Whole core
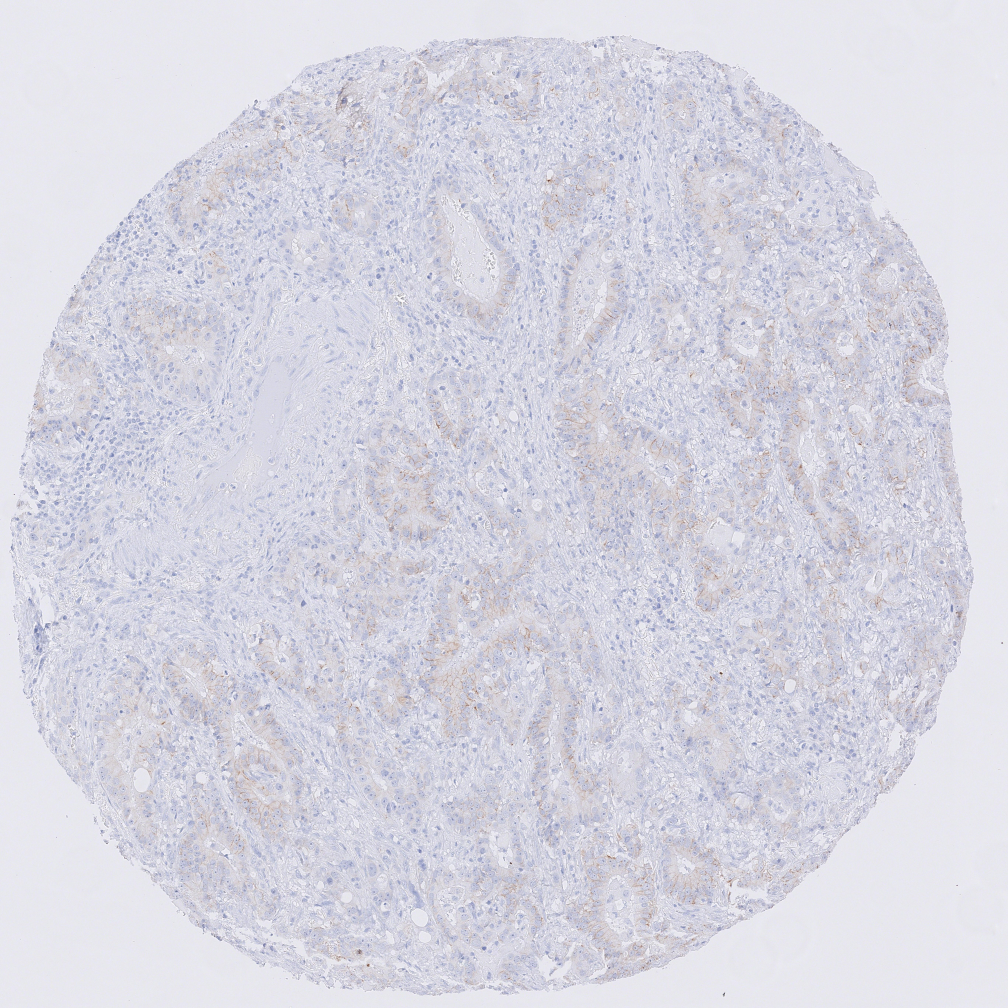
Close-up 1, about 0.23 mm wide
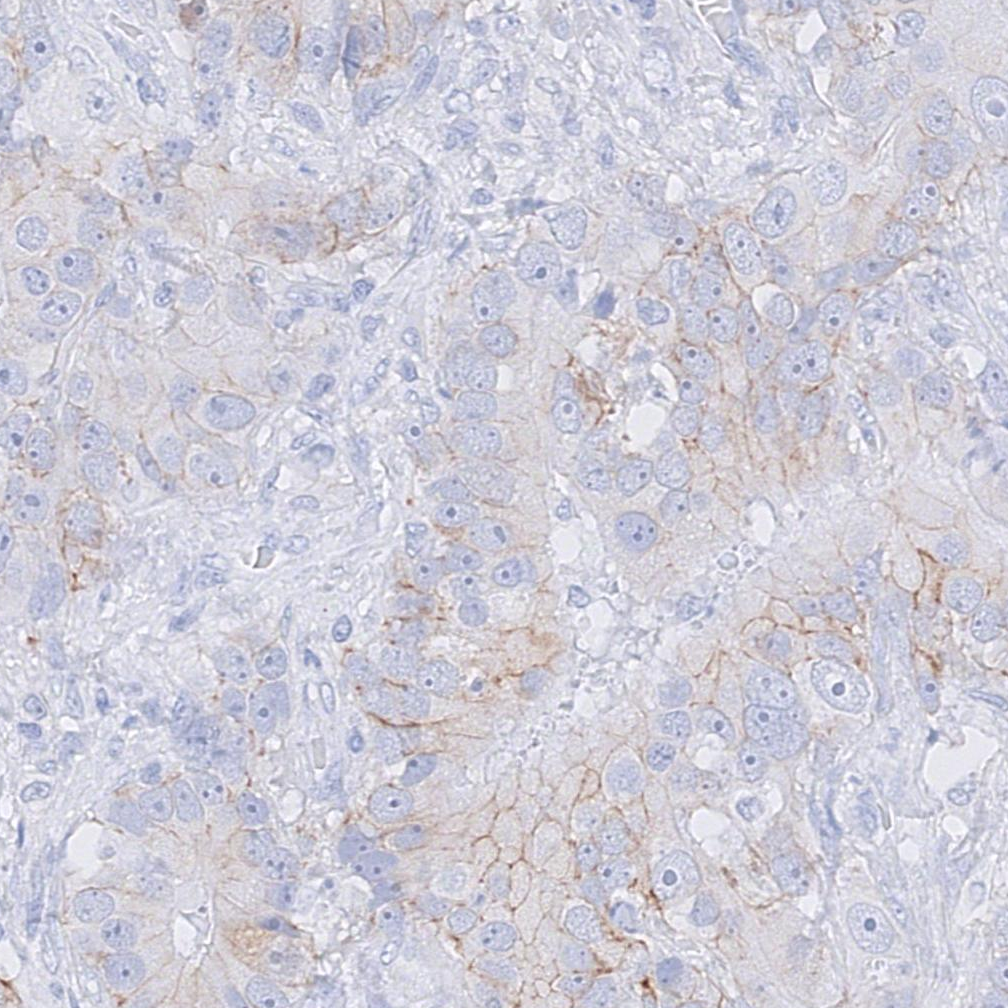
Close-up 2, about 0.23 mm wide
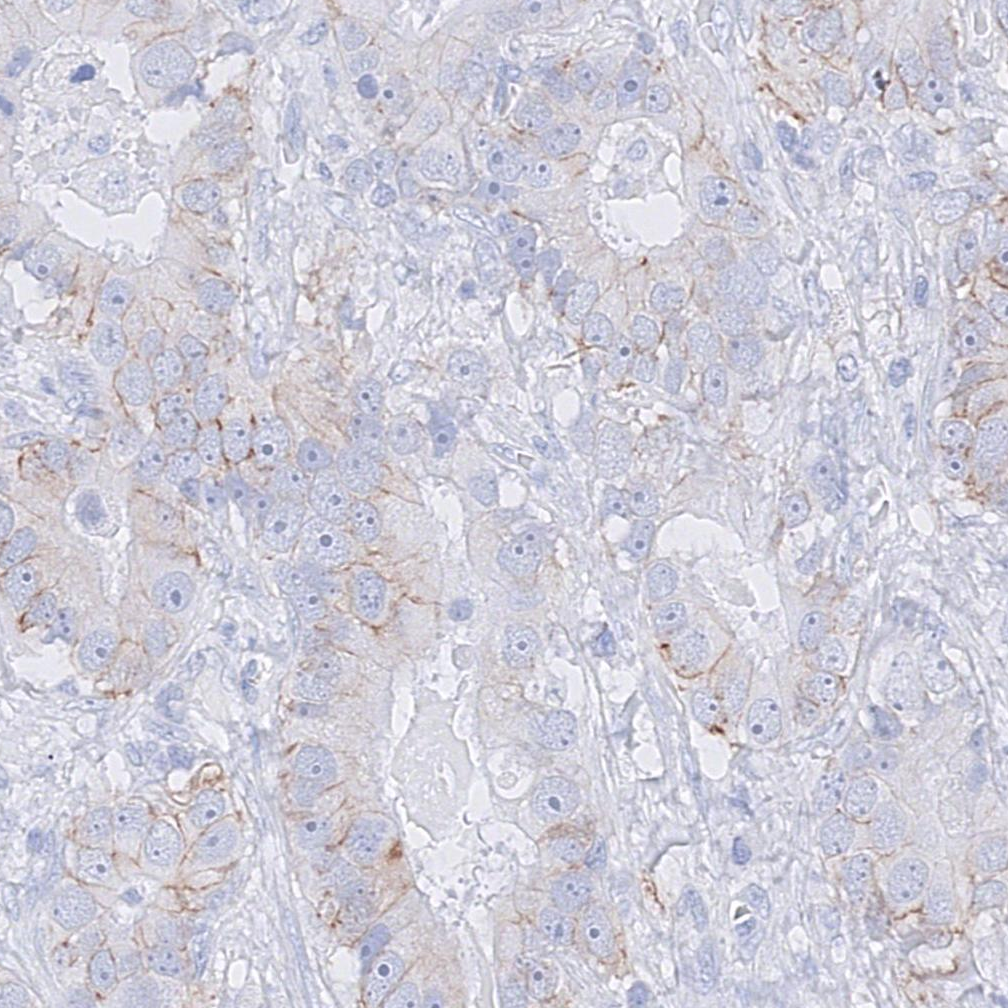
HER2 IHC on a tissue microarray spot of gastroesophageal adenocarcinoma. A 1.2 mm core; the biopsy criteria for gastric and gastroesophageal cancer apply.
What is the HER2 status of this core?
HER2 status: negative.